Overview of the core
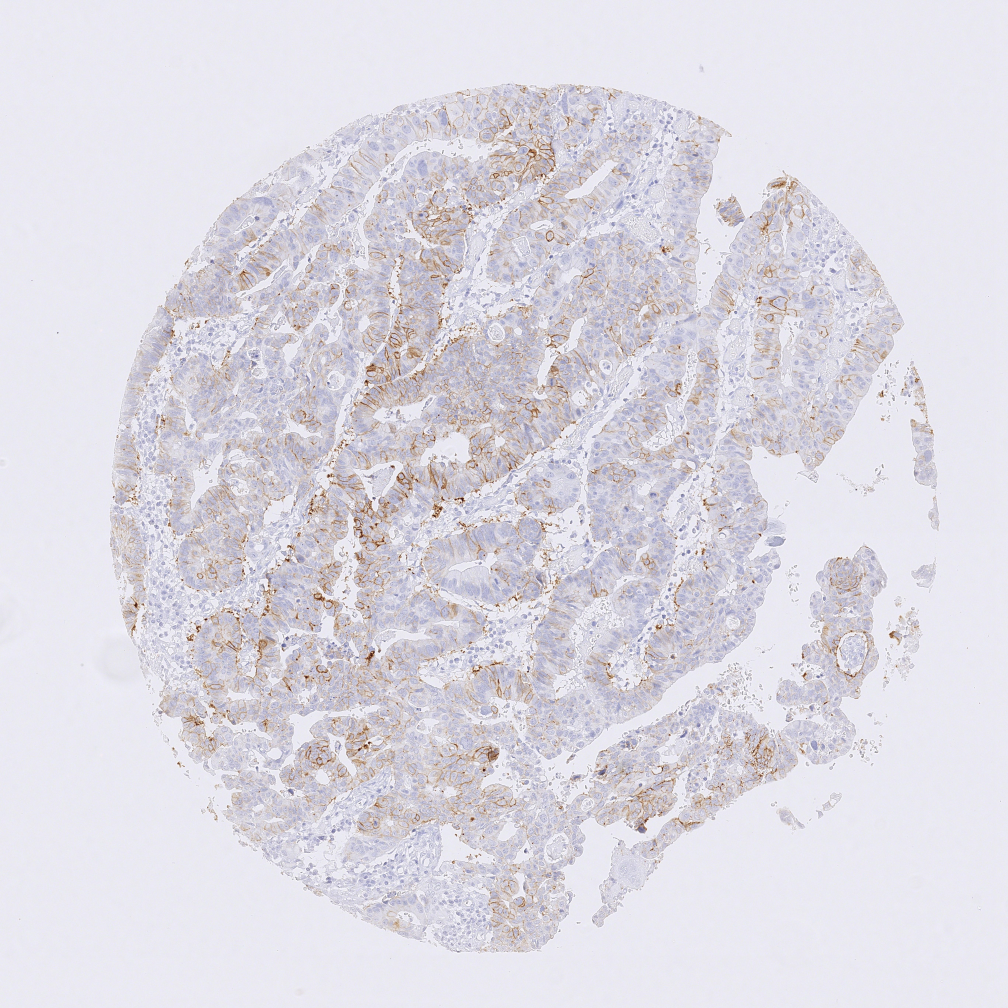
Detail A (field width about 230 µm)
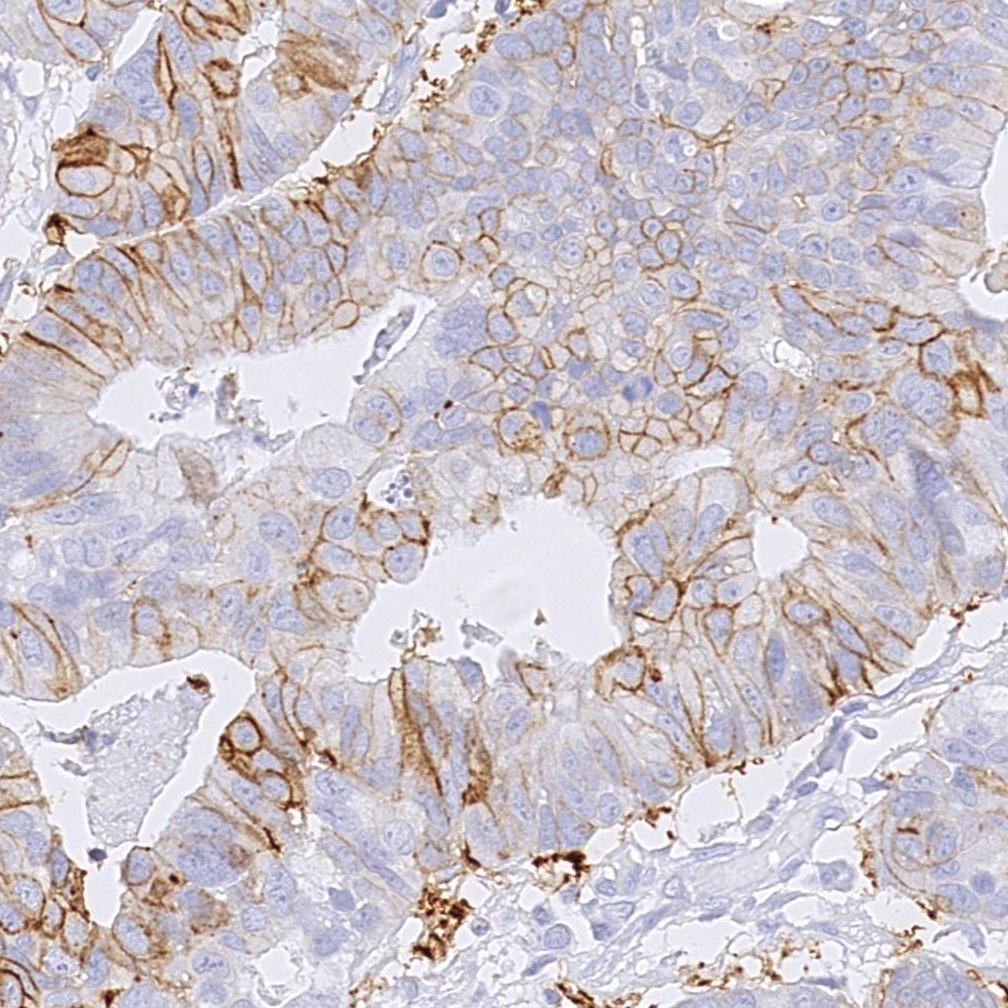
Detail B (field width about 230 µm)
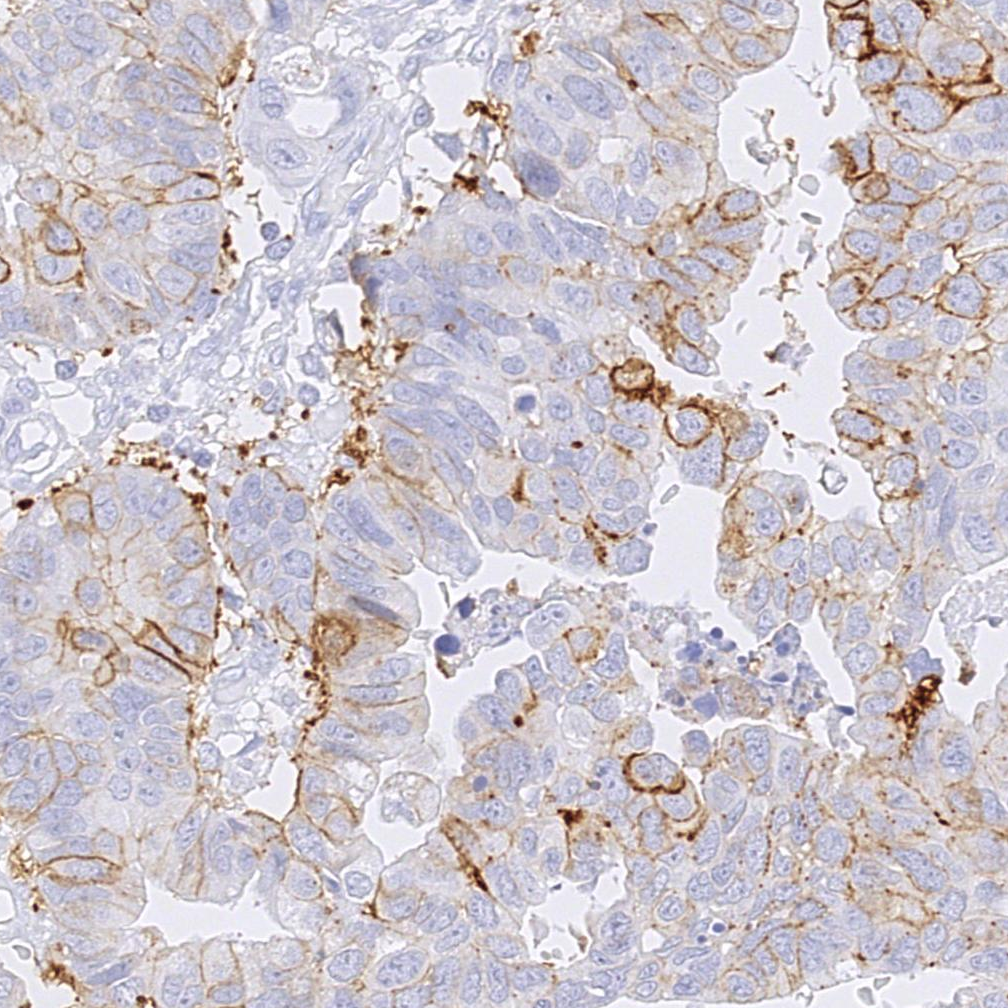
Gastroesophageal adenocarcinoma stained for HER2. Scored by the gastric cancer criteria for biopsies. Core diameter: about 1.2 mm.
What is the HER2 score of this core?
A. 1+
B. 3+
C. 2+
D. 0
C. 2+
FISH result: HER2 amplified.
IHC 2+ with this result gives a final HER2 status of positive.